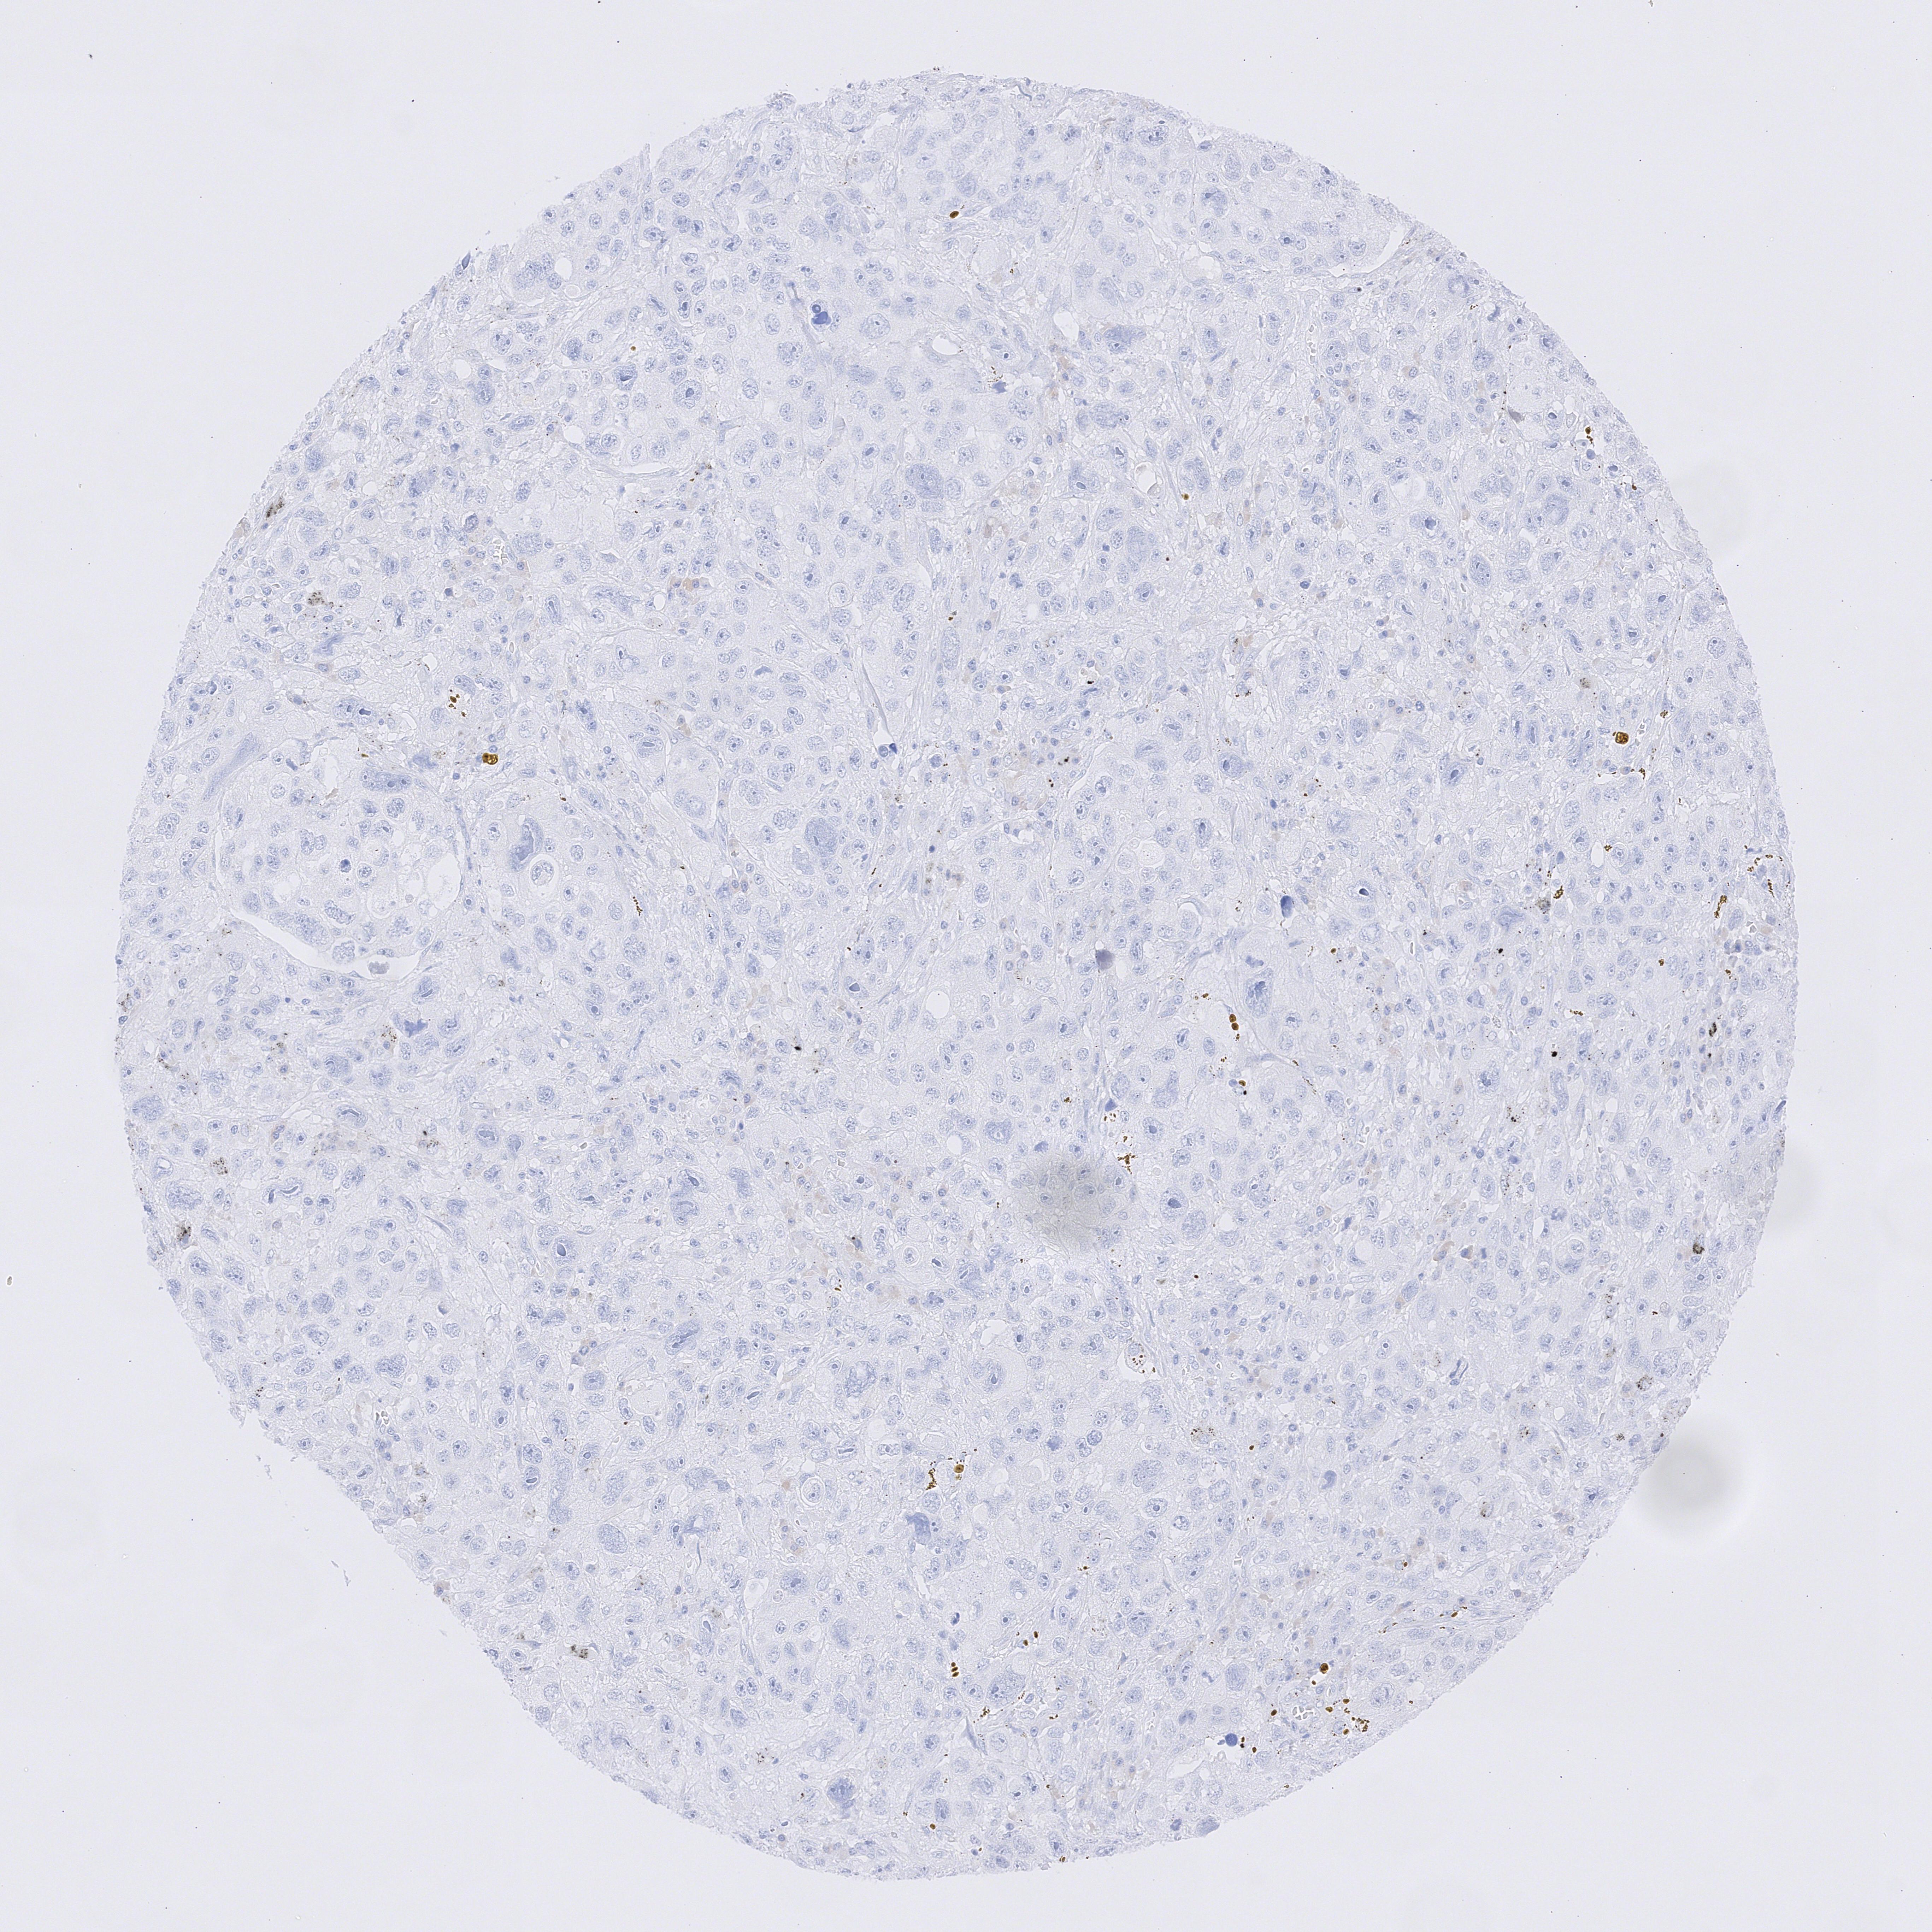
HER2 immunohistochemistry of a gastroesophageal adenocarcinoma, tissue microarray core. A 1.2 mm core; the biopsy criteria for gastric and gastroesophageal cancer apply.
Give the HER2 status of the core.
The core is HER2-negative.